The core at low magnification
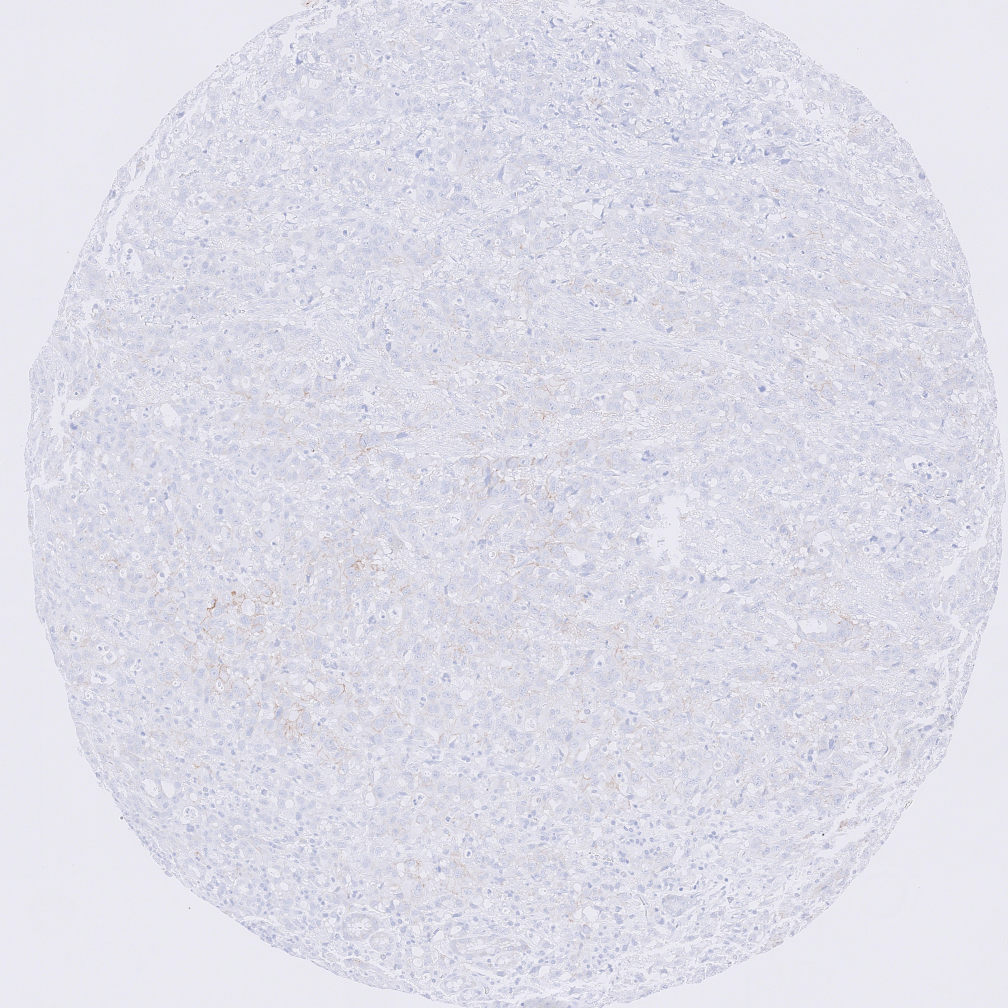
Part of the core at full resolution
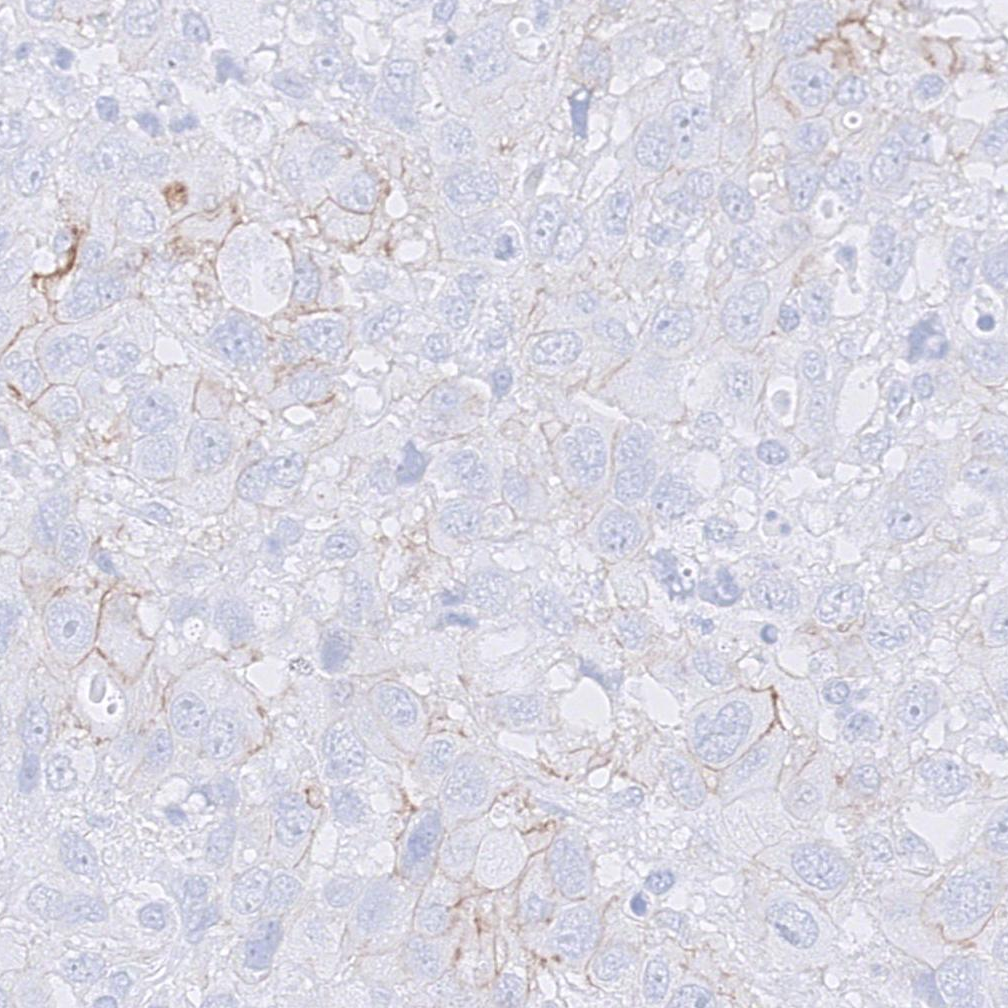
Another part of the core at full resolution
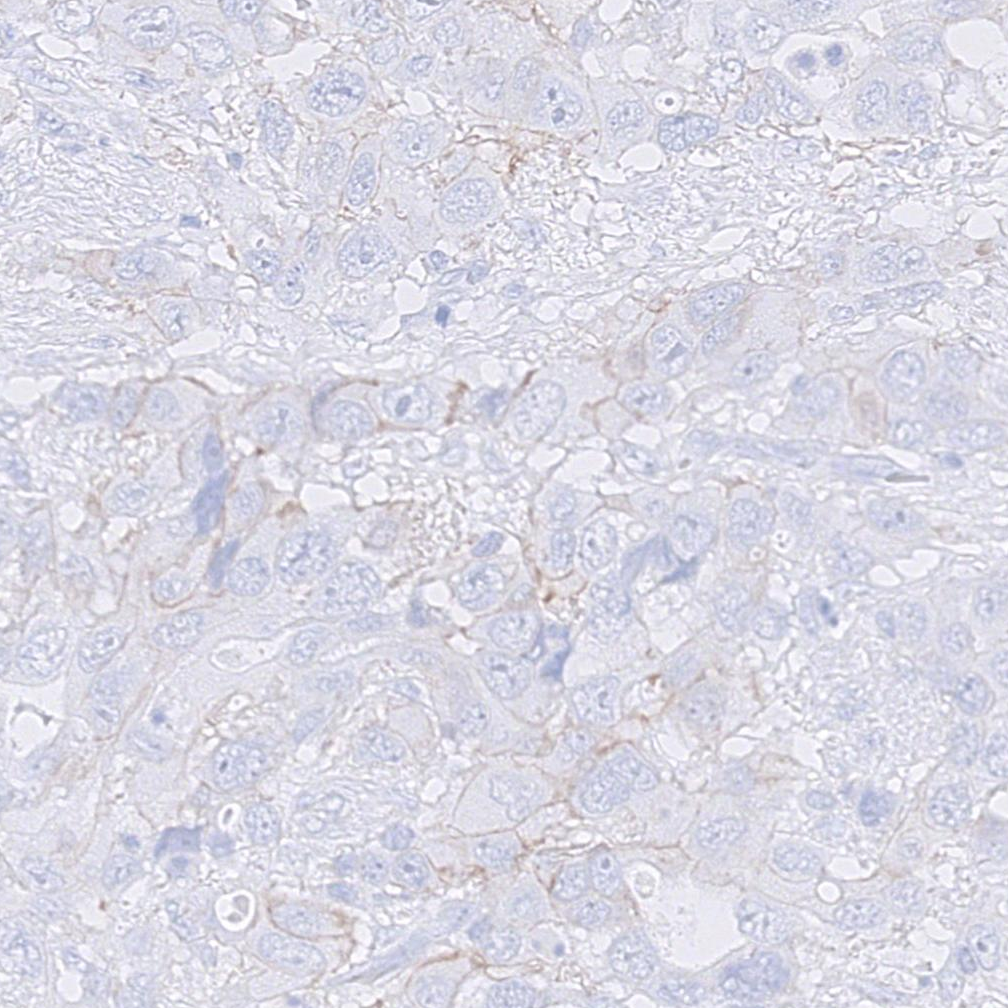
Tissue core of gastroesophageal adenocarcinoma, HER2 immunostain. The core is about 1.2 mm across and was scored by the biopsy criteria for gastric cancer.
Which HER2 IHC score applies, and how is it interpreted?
Score 0, which is negative.